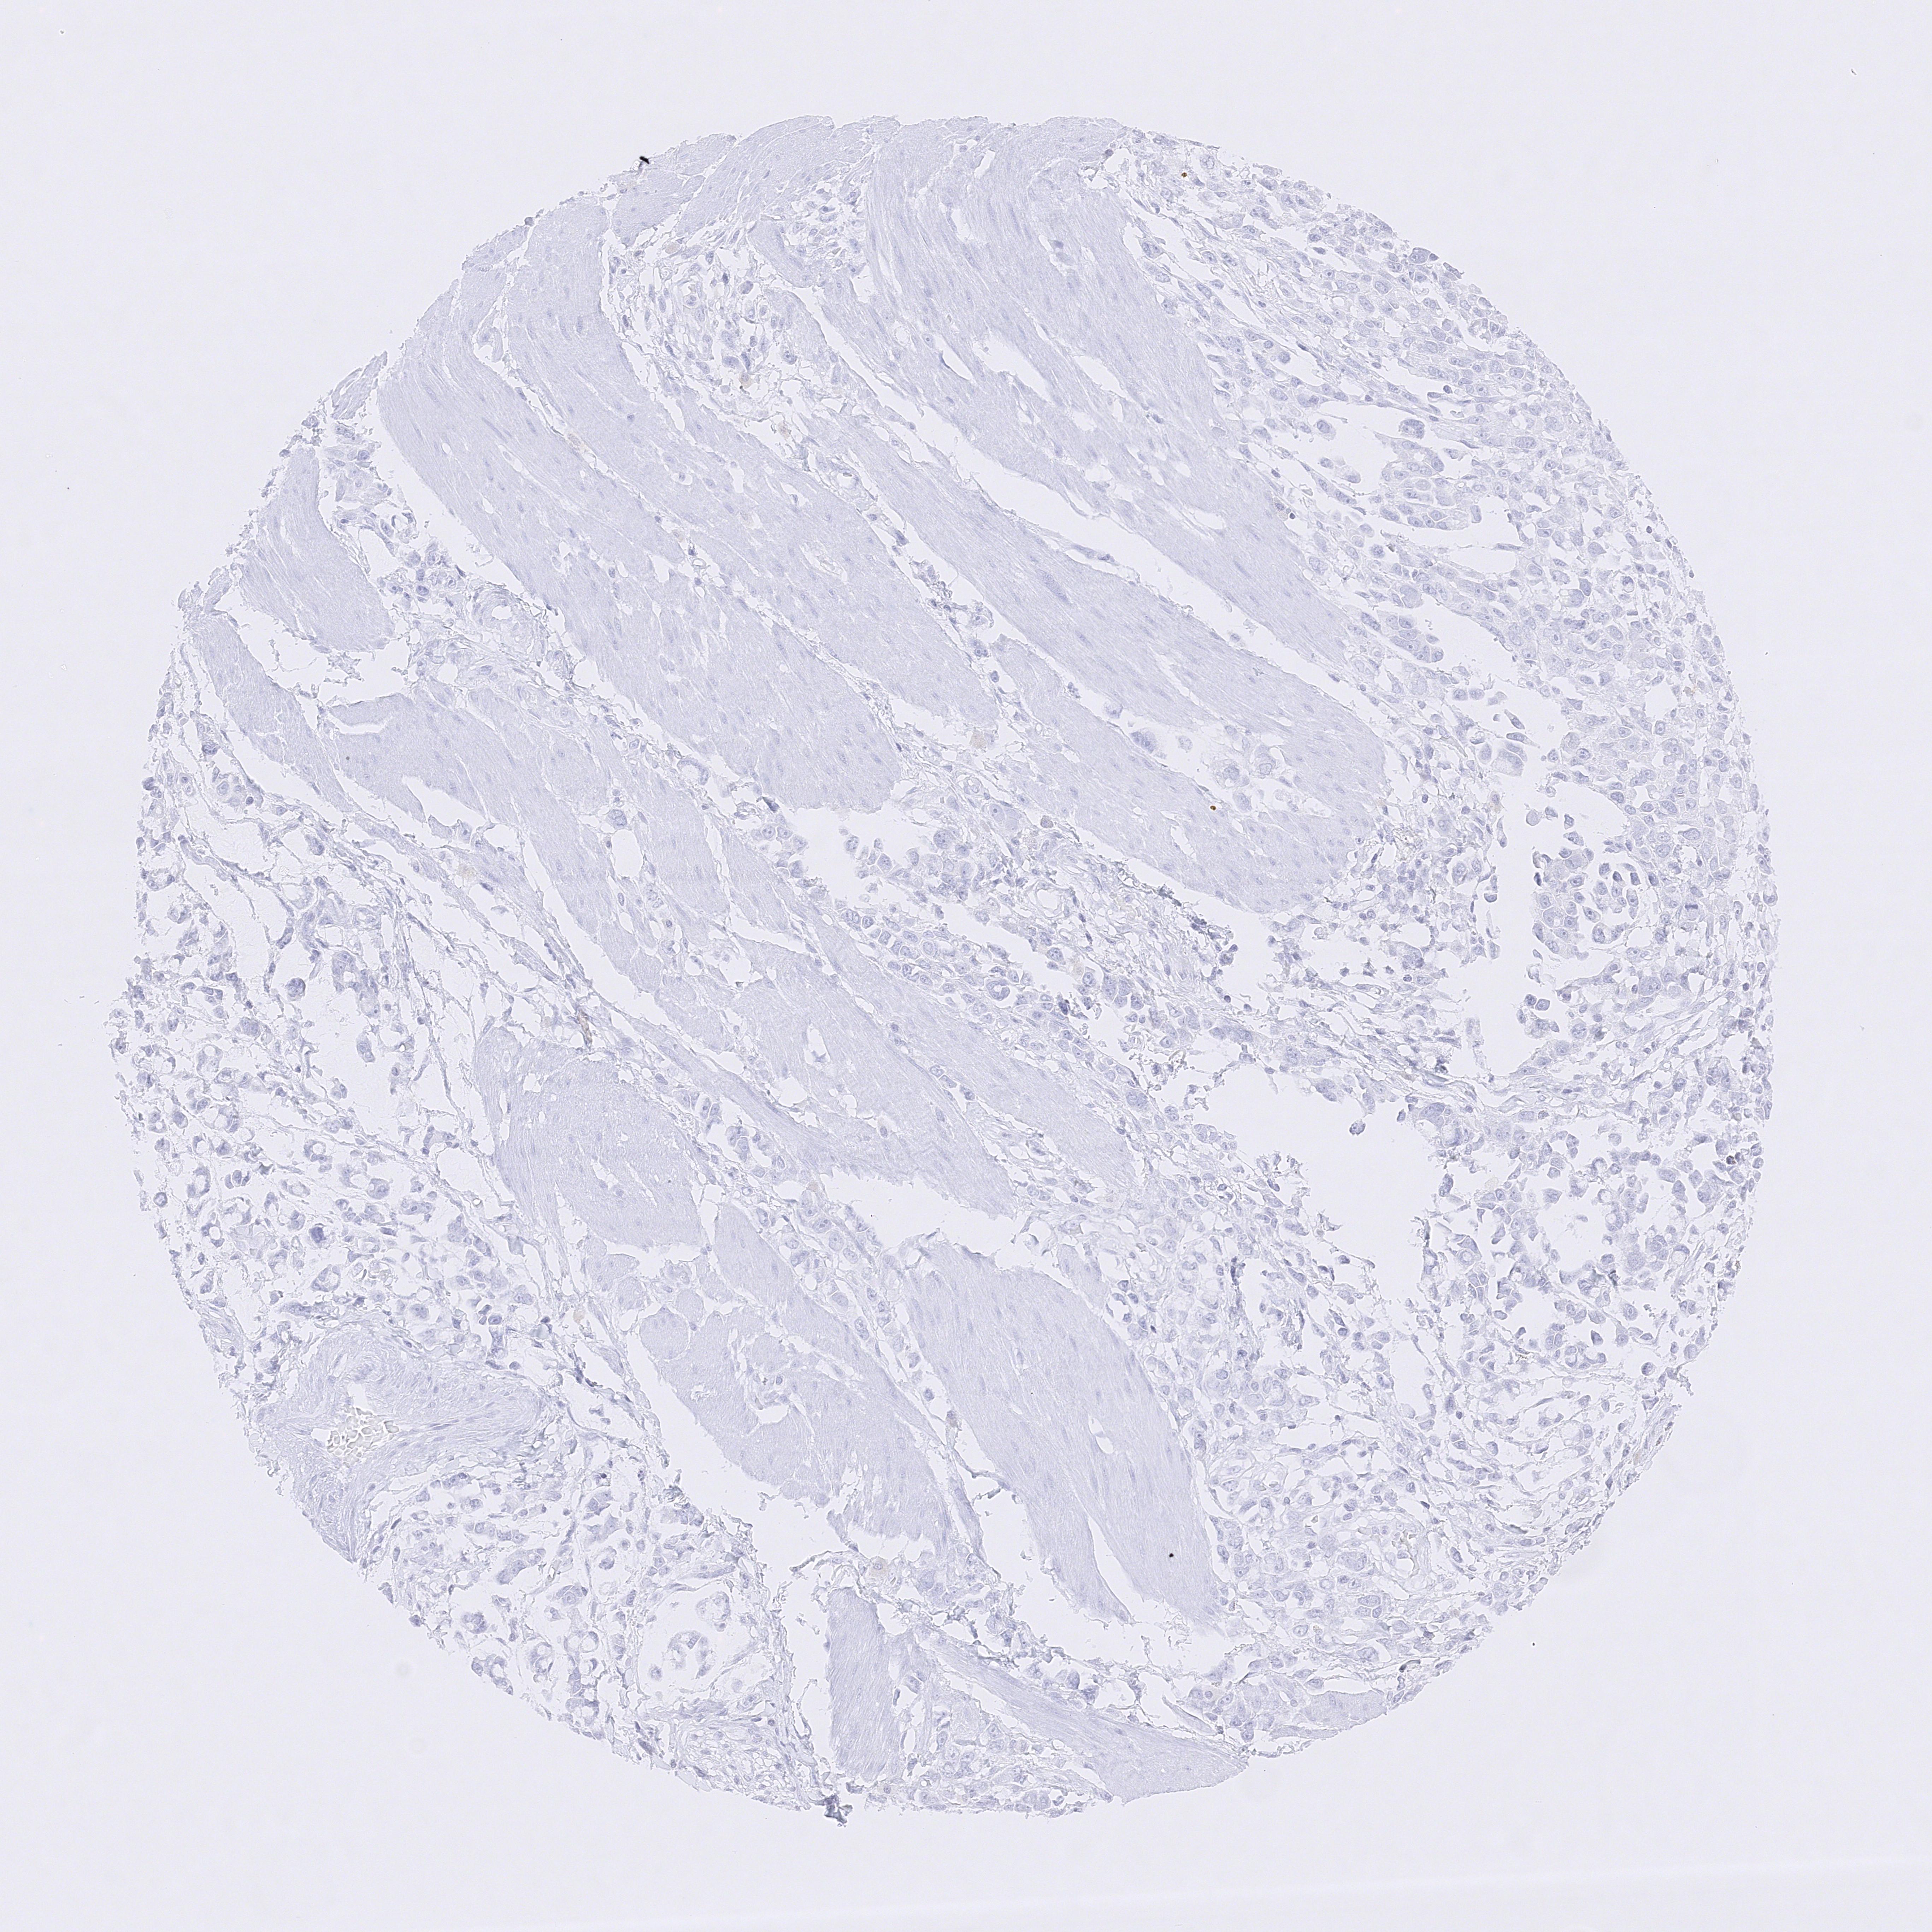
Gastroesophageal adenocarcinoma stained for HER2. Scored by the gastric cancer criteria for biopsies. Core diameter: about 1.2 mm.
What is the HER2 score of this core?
HER2 IHC score: 0 (negative).